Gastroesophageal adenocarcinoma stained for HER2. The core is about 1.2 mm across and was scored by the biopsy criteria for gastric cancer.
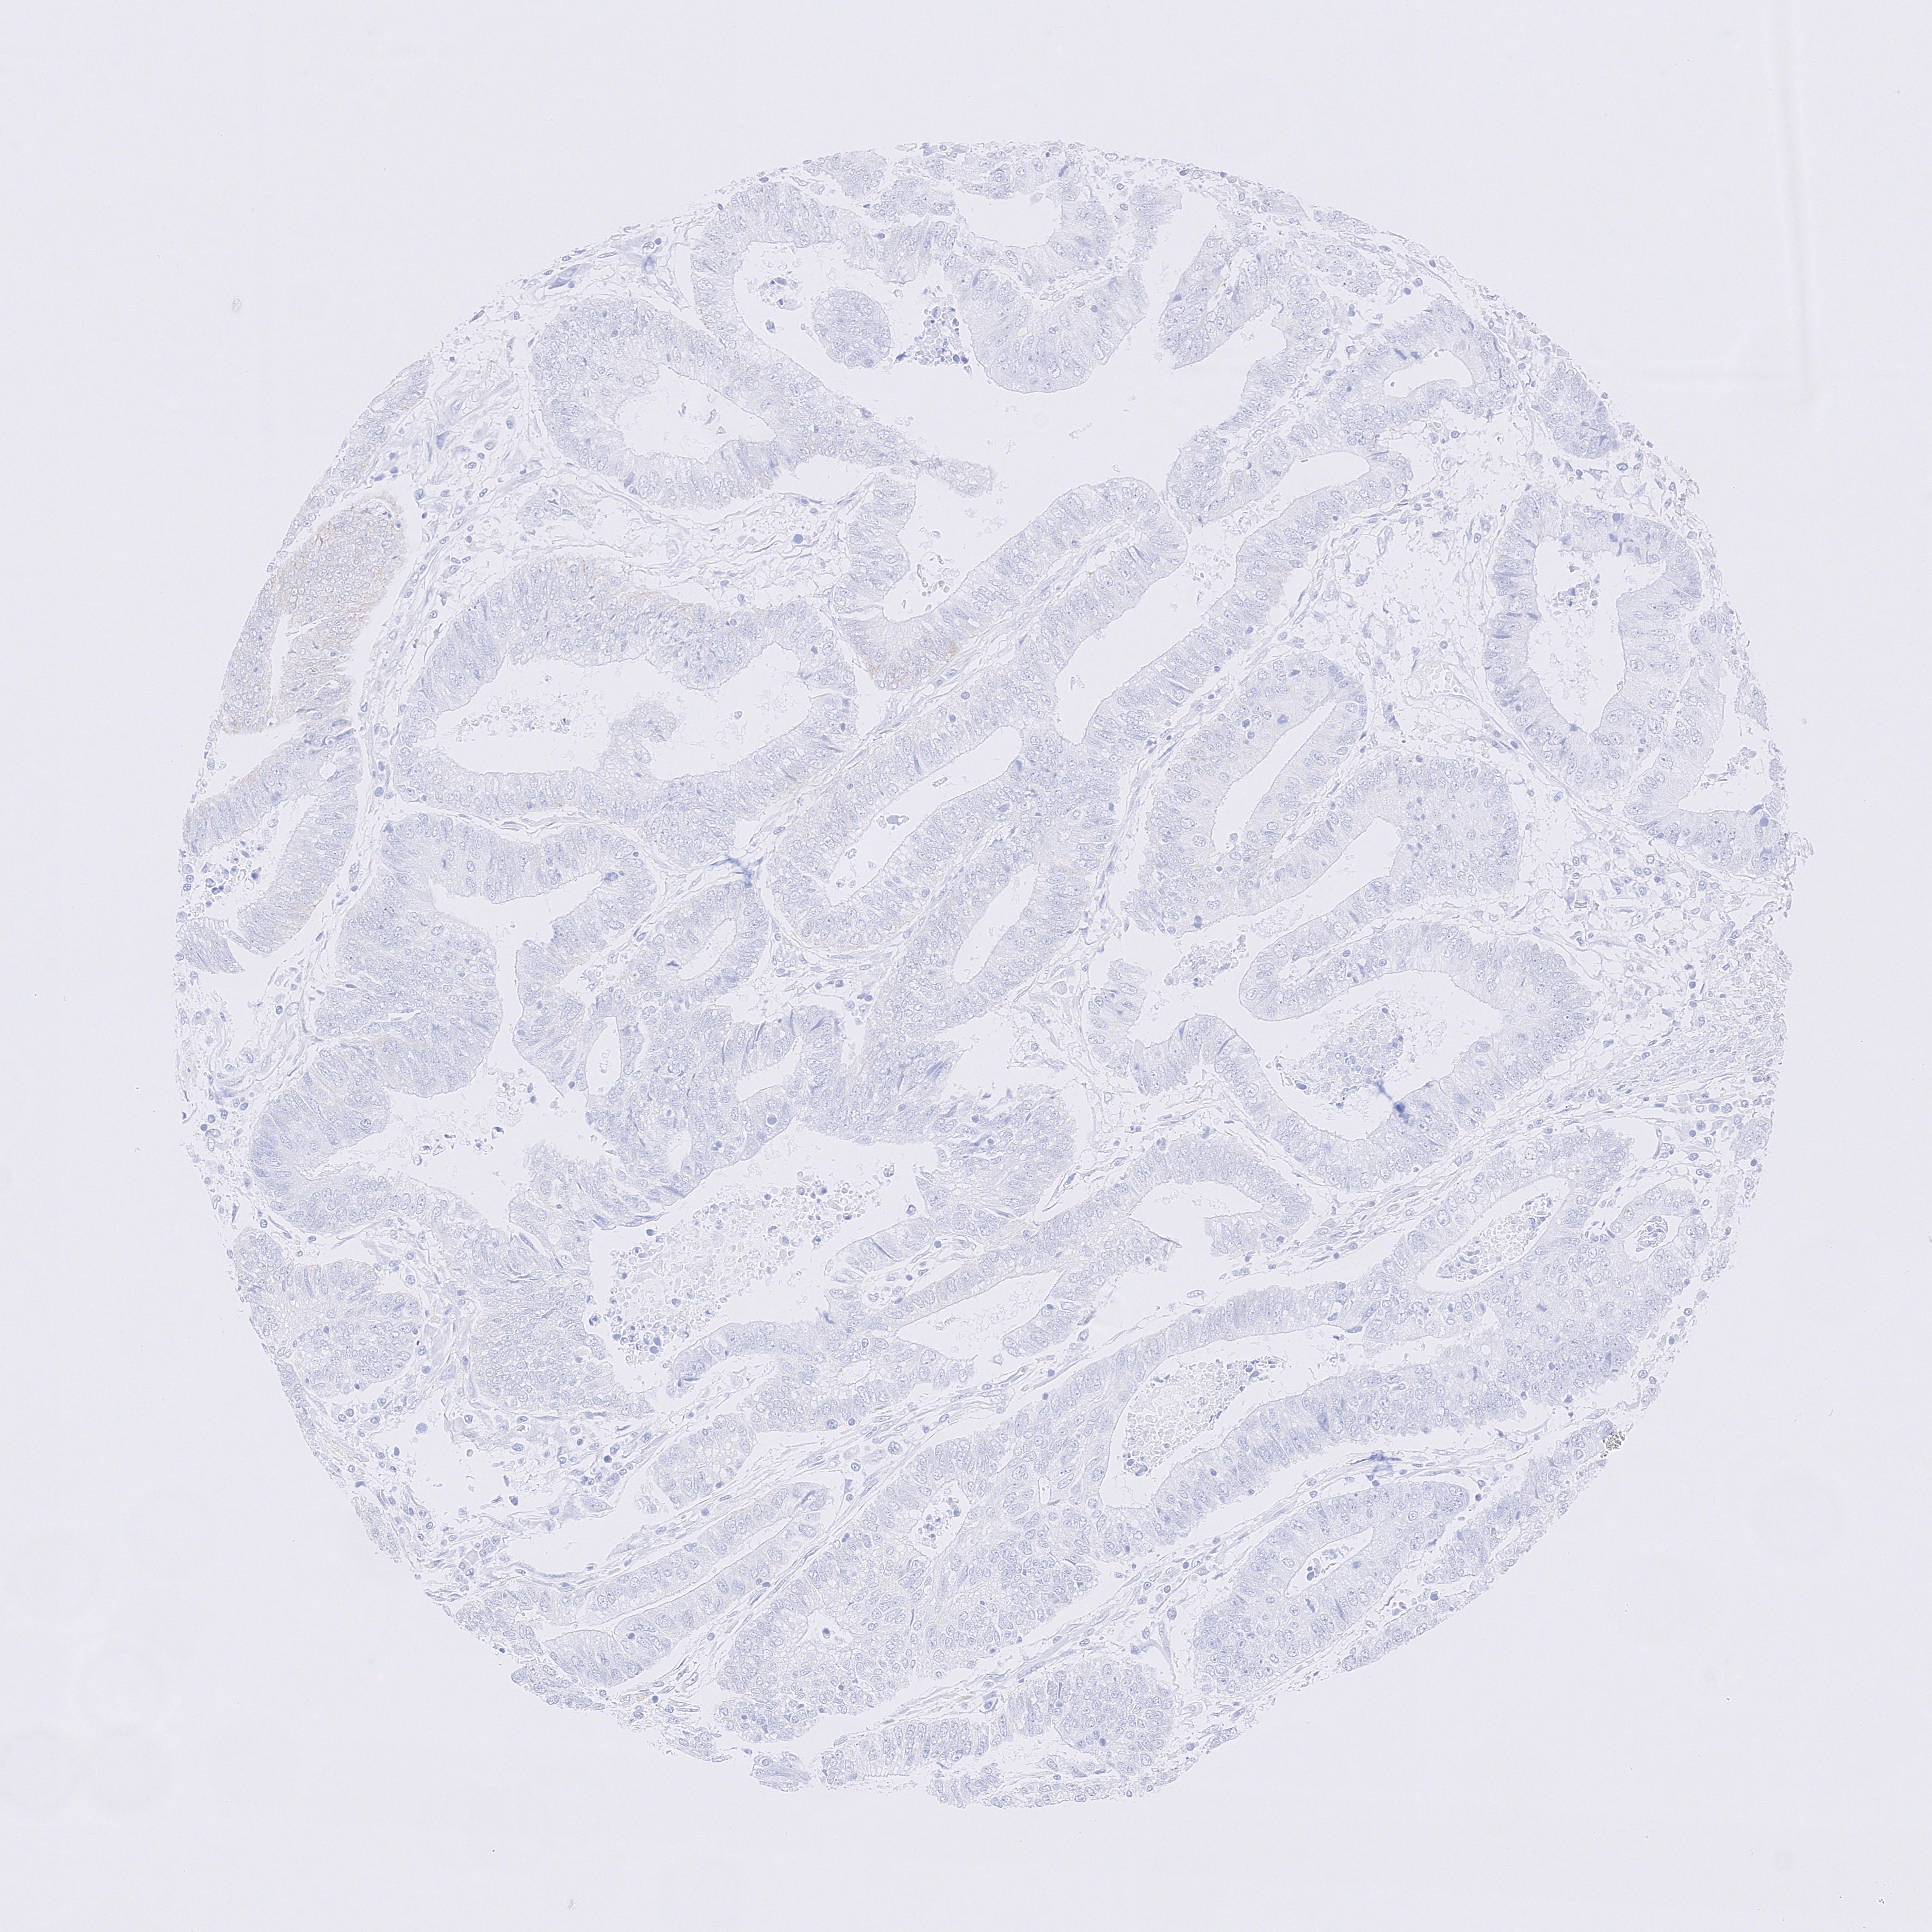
{"her2_score": "0", "interpretation": "negative"}